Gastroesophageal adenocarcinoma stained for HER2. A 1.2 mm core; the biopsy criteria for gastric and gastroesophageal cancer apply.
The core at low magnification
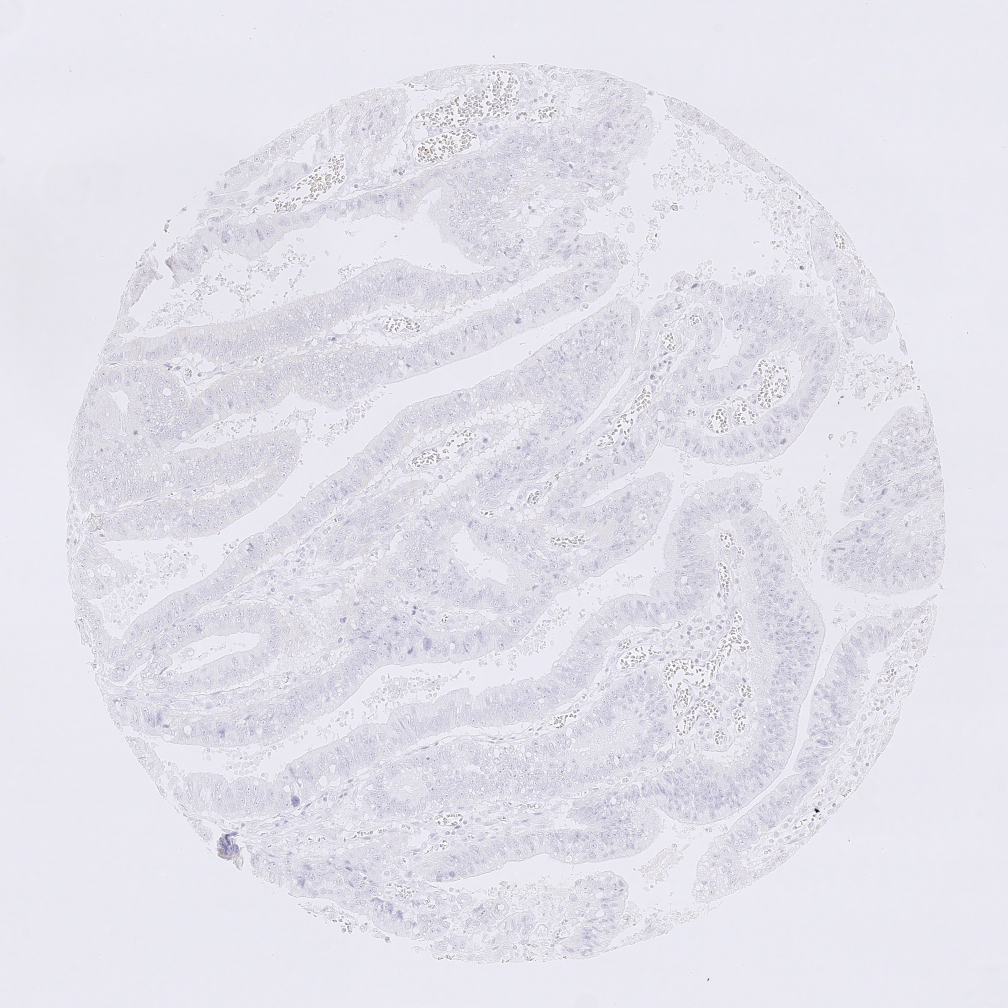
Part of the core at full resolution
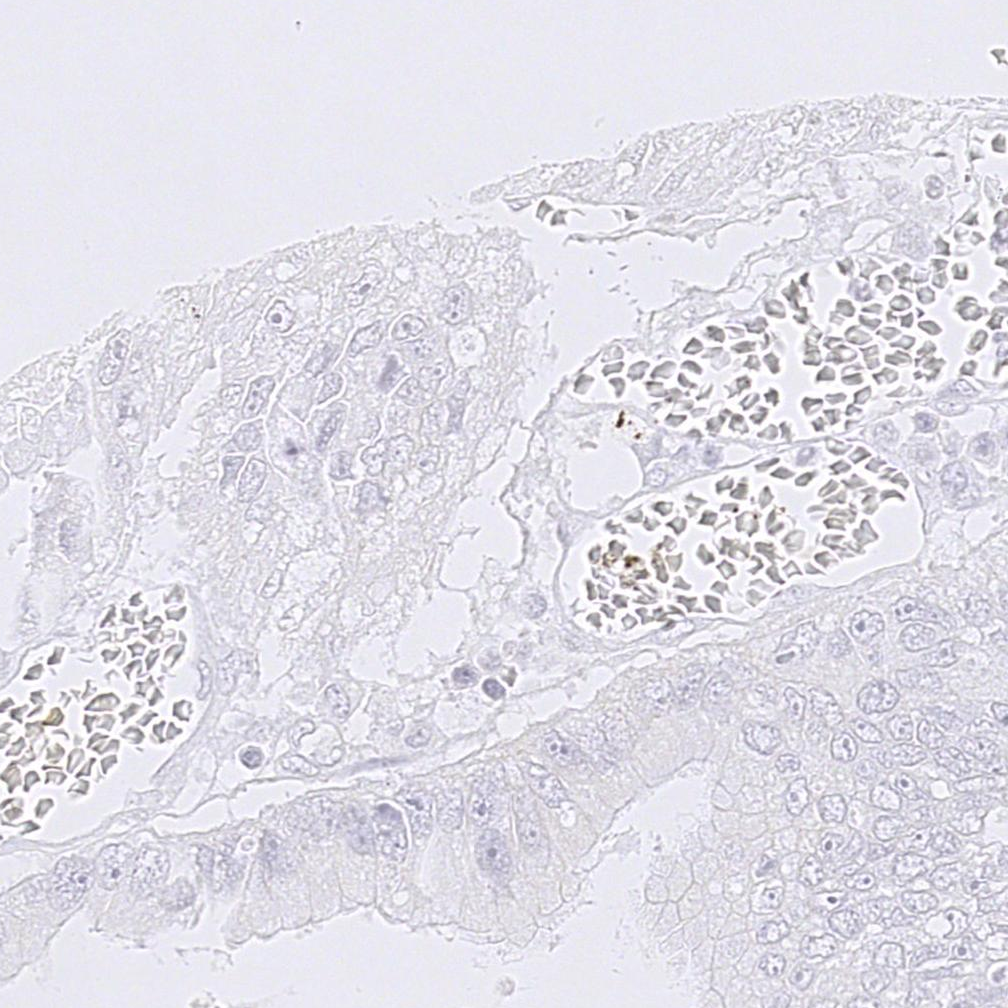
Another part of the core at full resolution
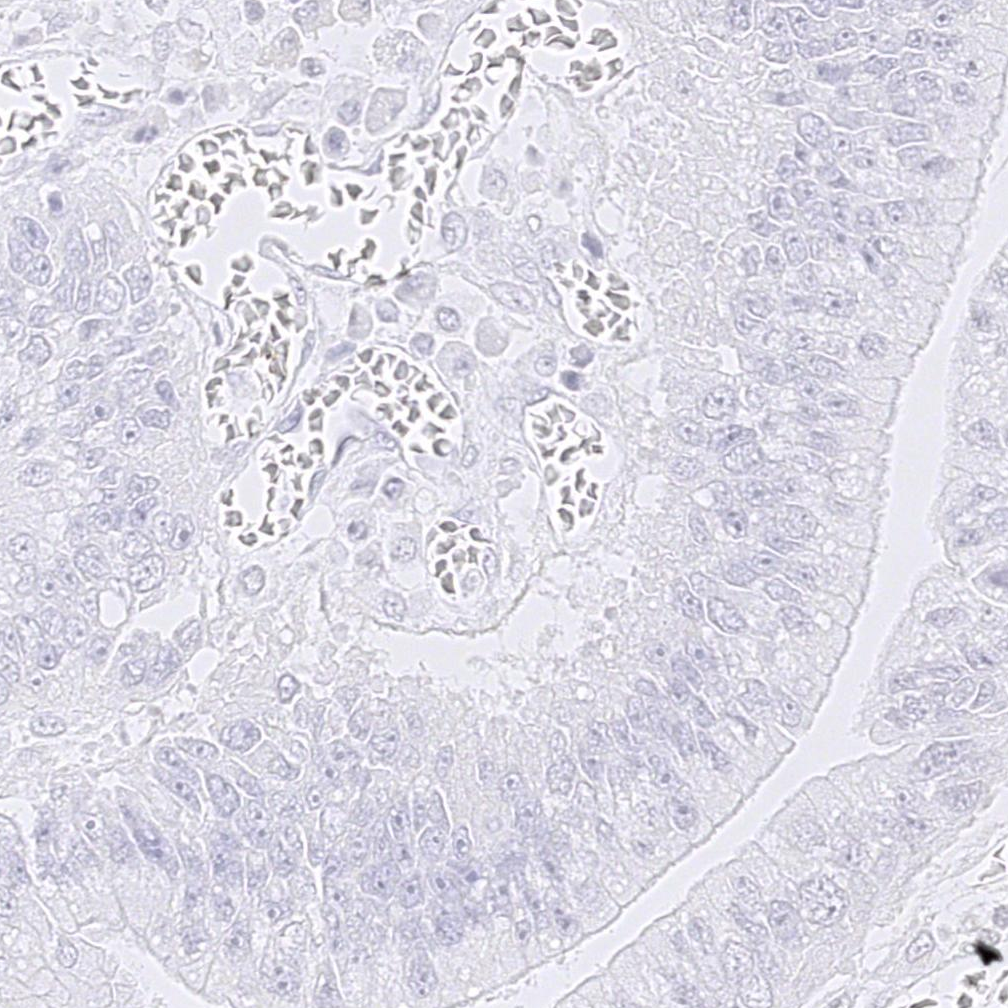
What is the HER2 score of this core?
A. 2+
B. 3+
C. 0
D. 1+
C. 0